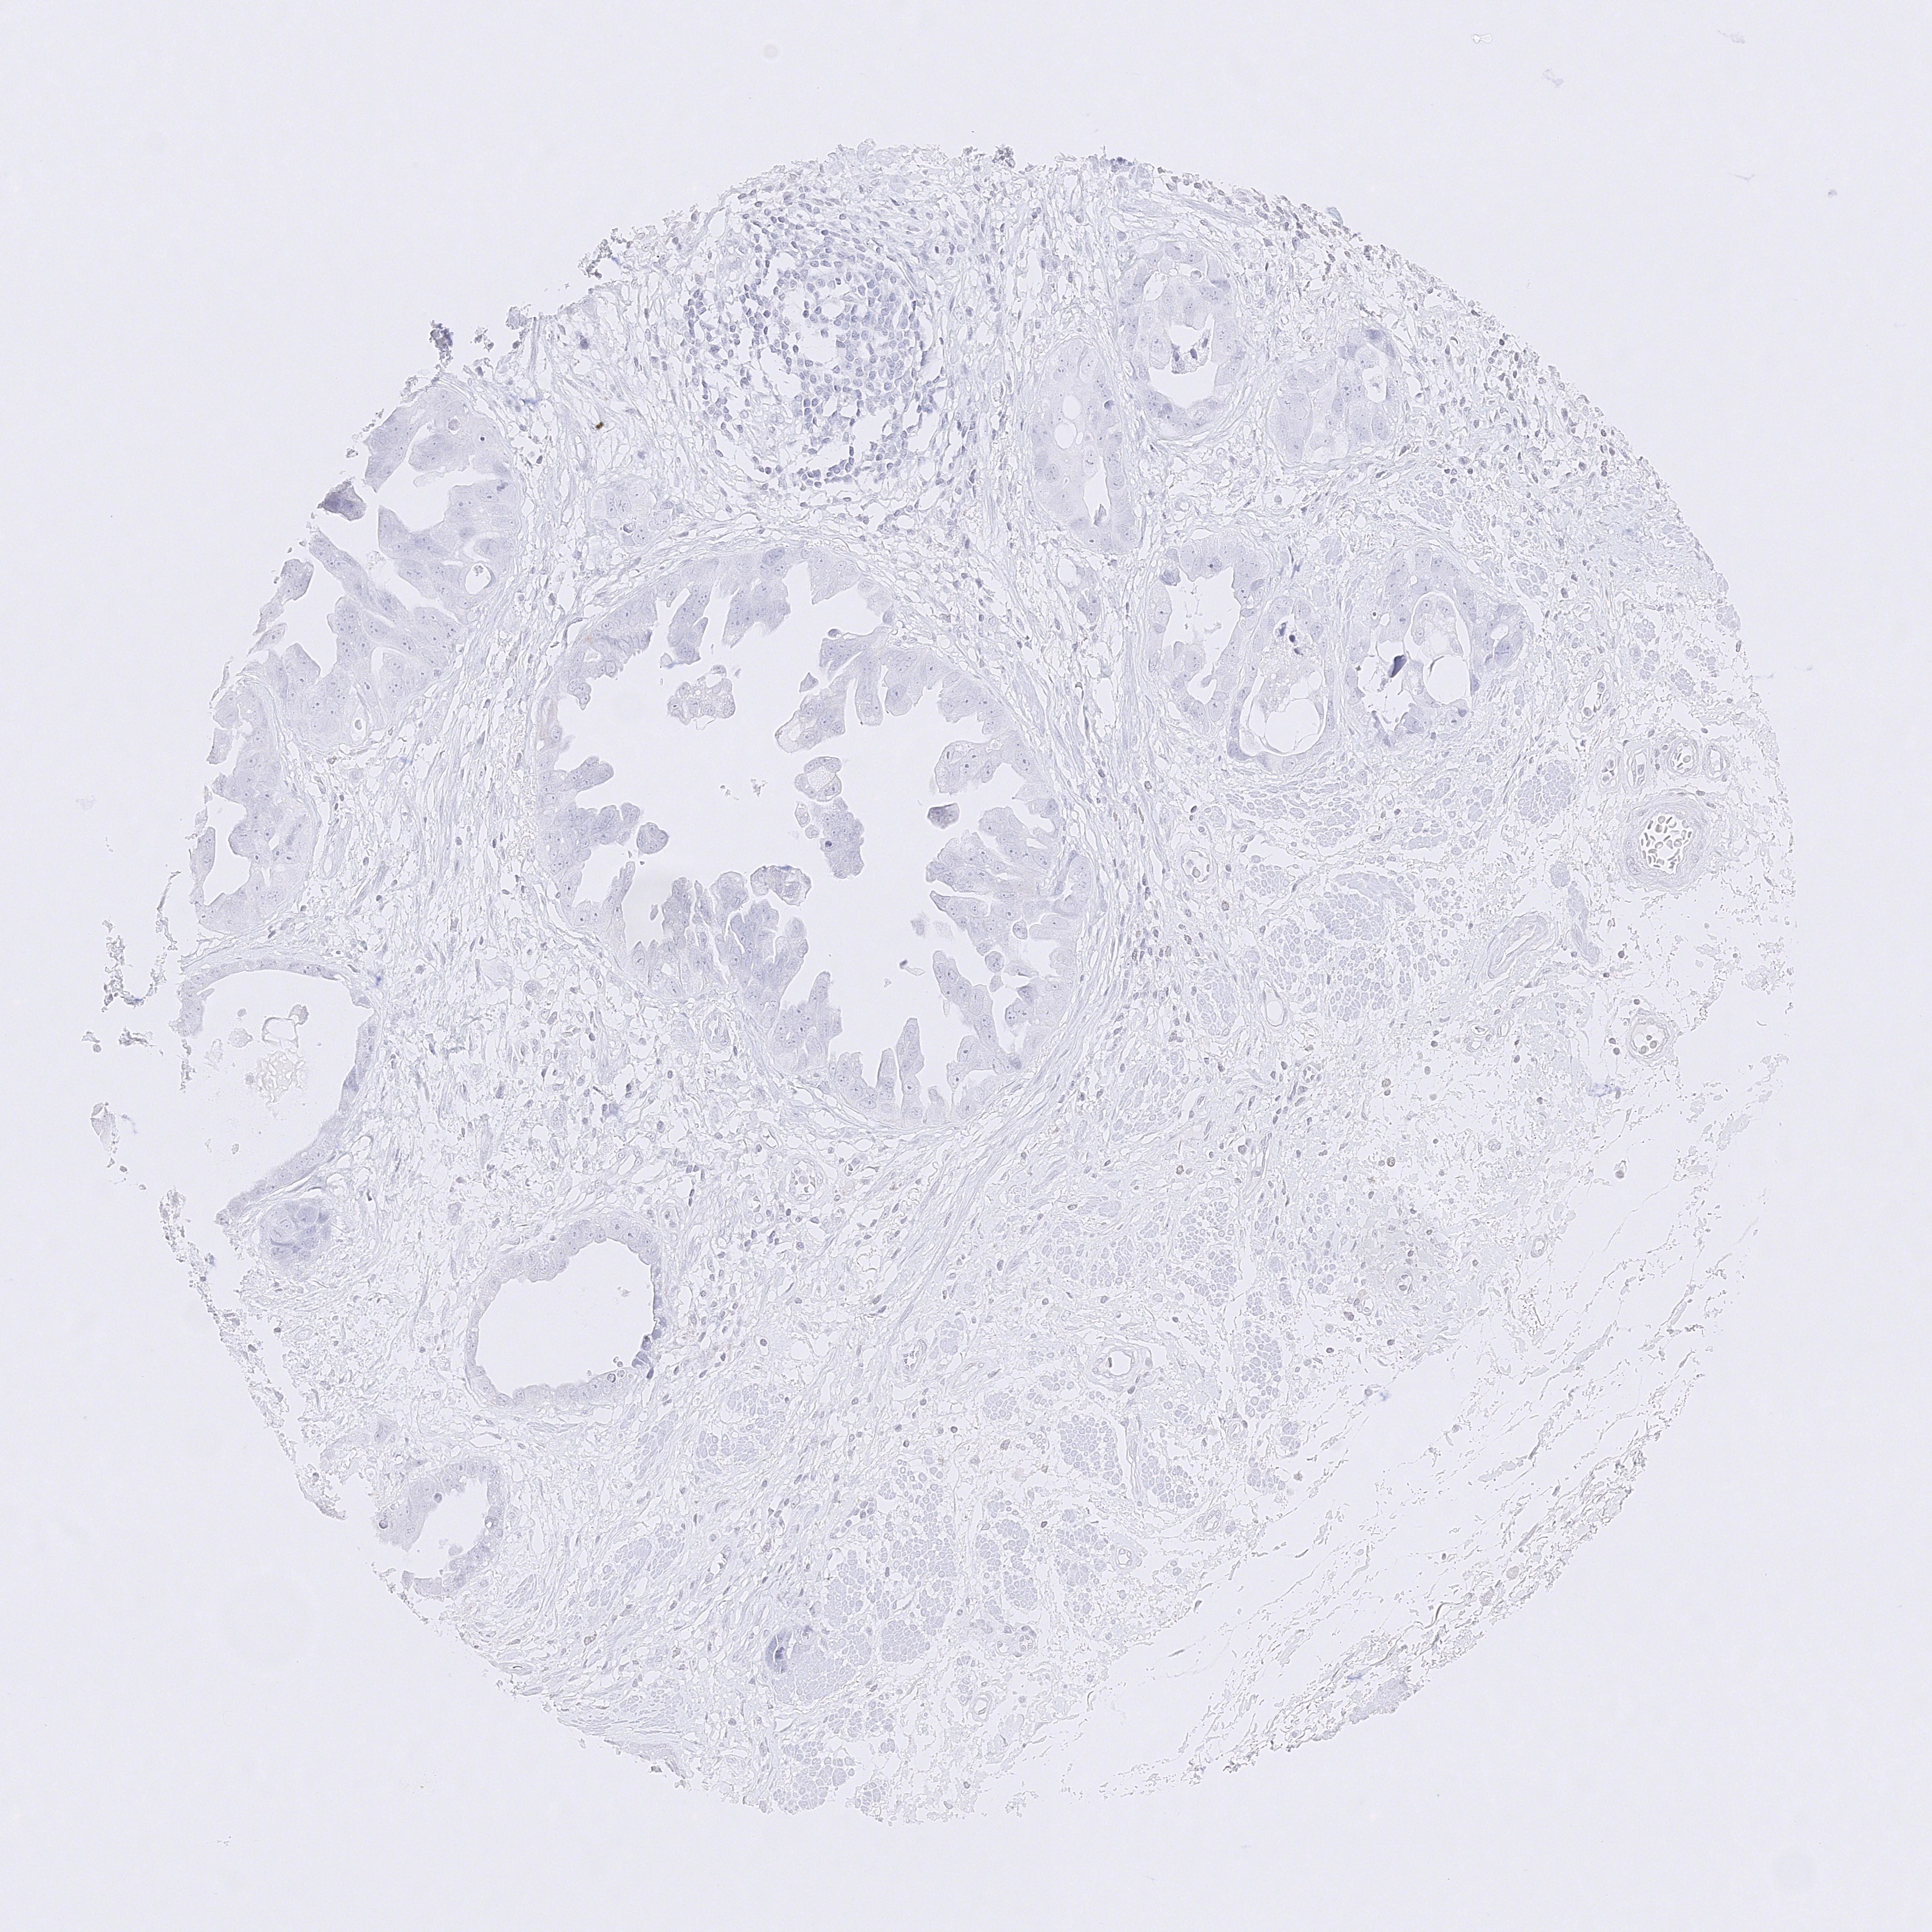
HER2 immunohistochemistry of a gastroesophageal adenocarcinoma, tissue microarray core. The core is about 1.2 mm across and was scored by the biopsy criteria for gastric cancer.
IHC score: 0
Interpretation: negative